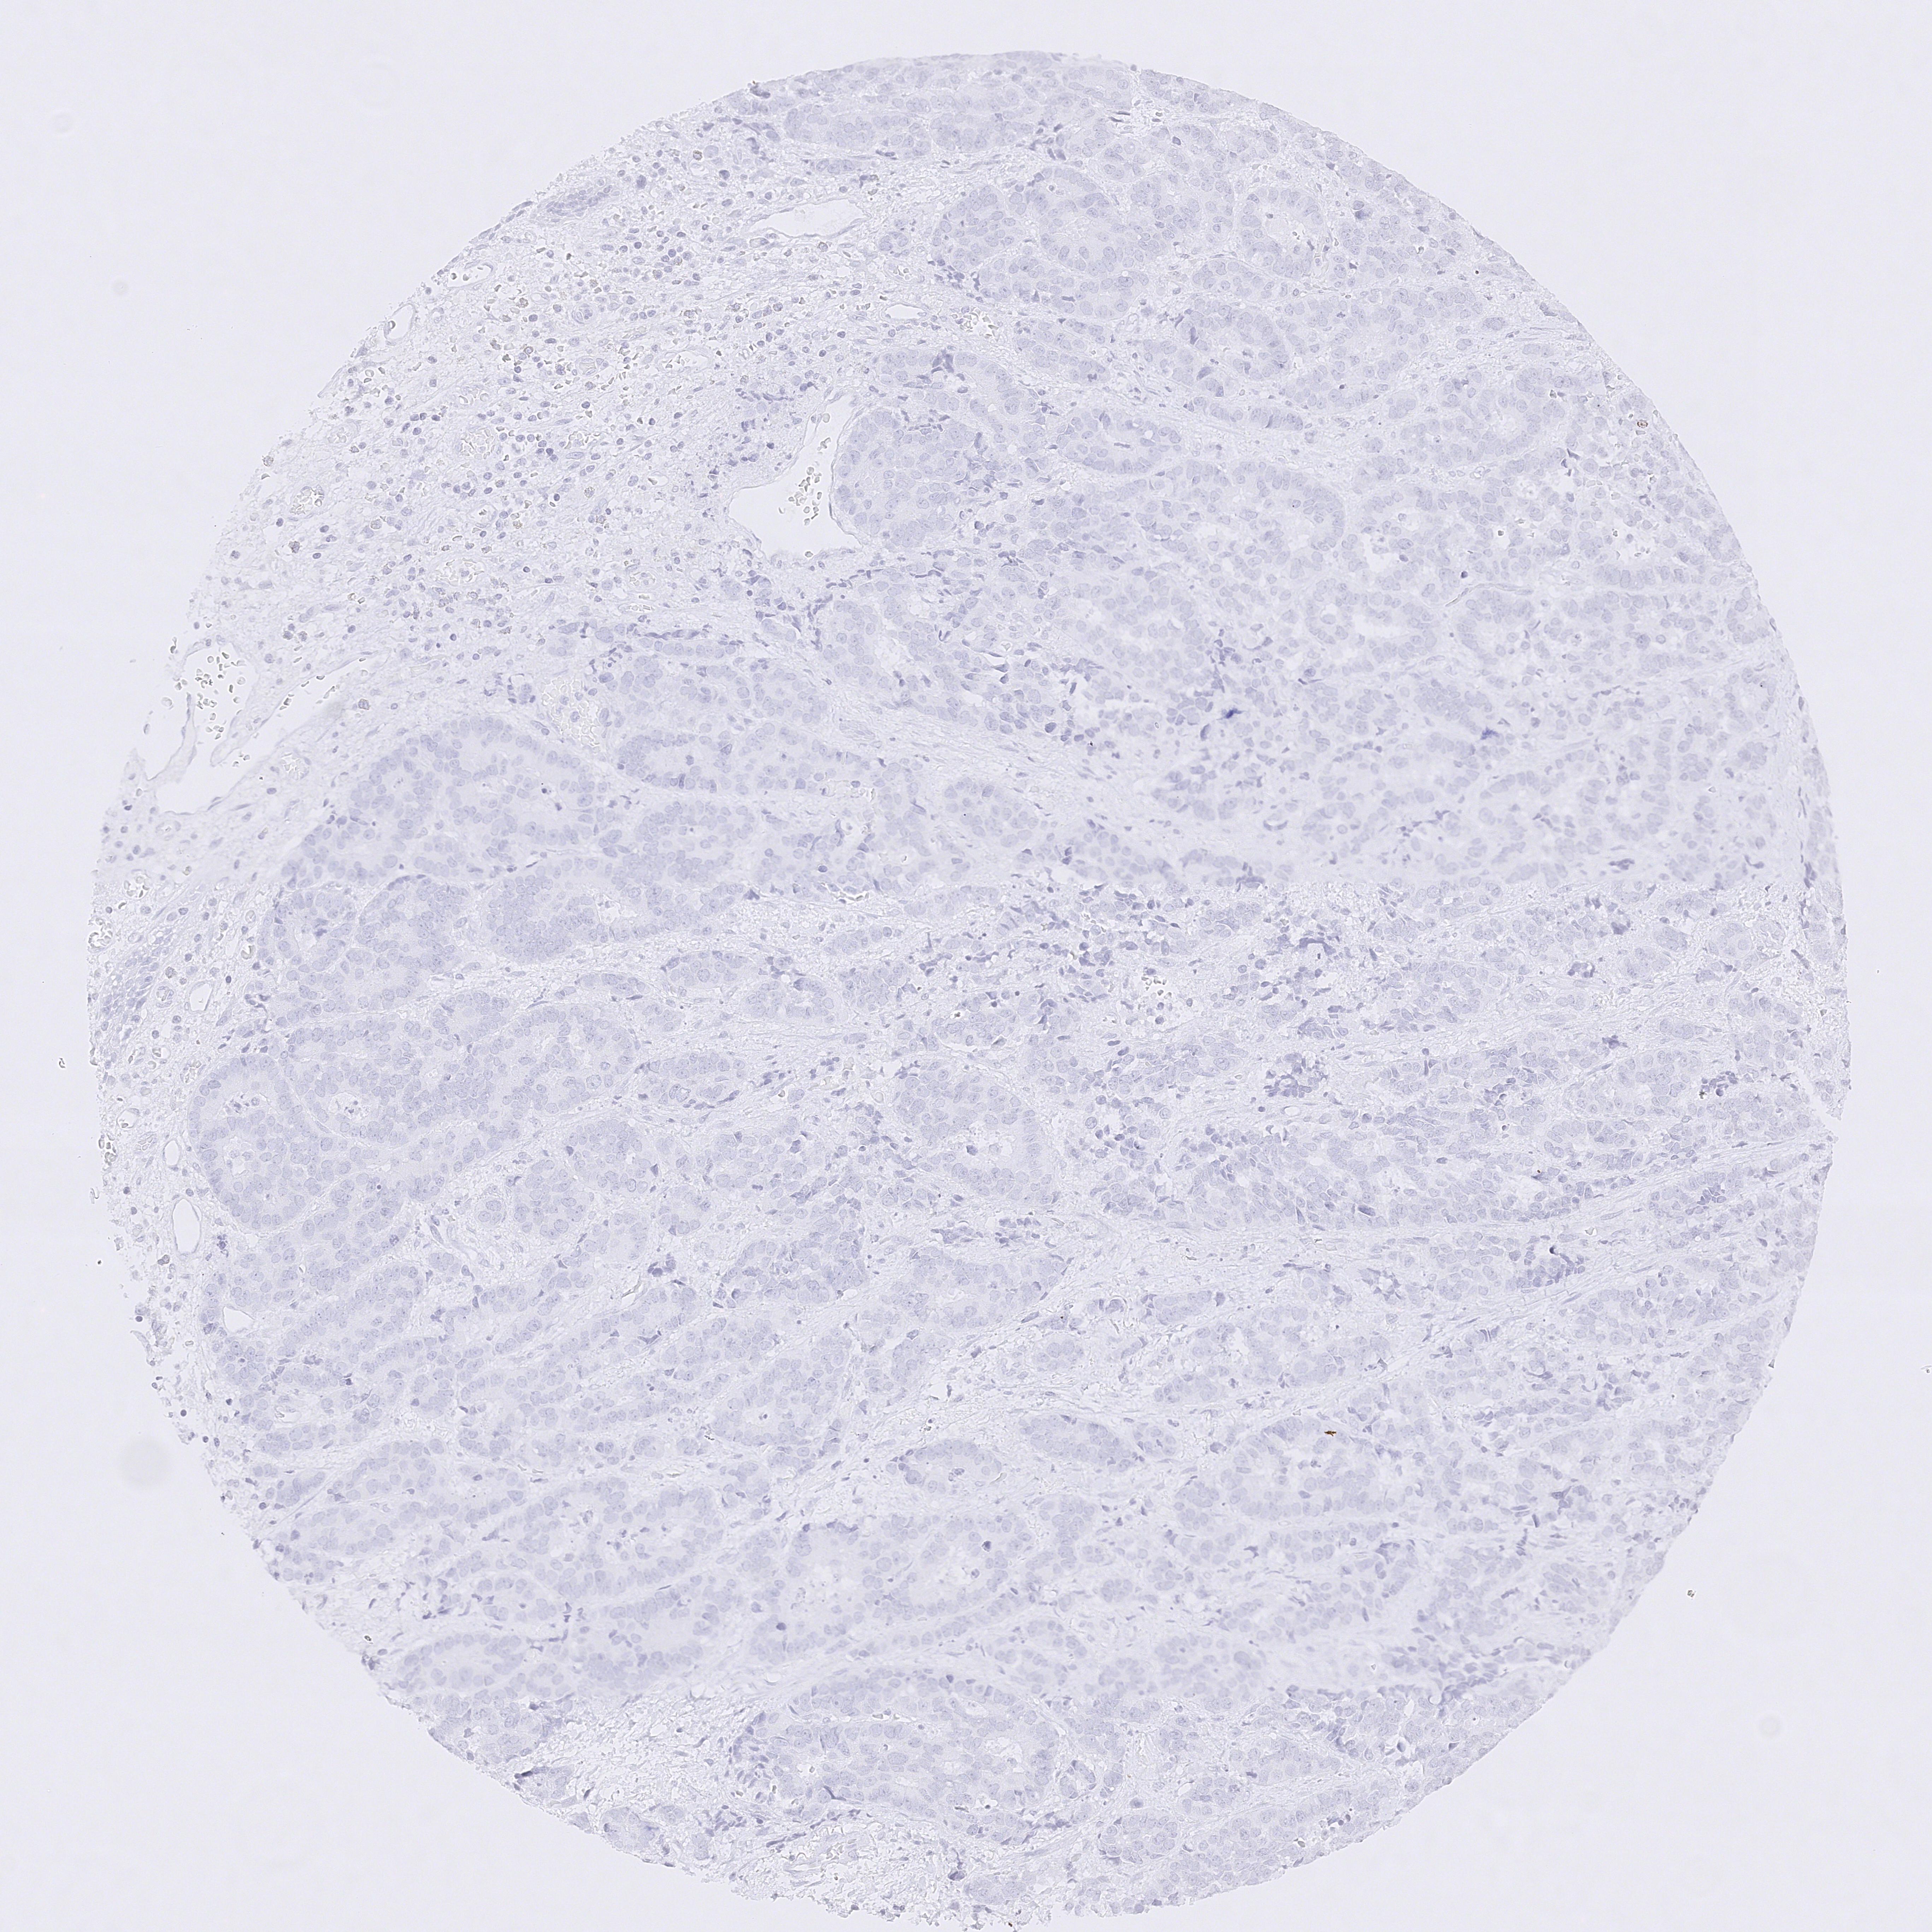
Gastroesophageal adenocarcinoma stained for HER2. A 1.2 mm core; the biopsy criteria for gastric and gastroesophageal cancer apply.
Score 0, which is negative.